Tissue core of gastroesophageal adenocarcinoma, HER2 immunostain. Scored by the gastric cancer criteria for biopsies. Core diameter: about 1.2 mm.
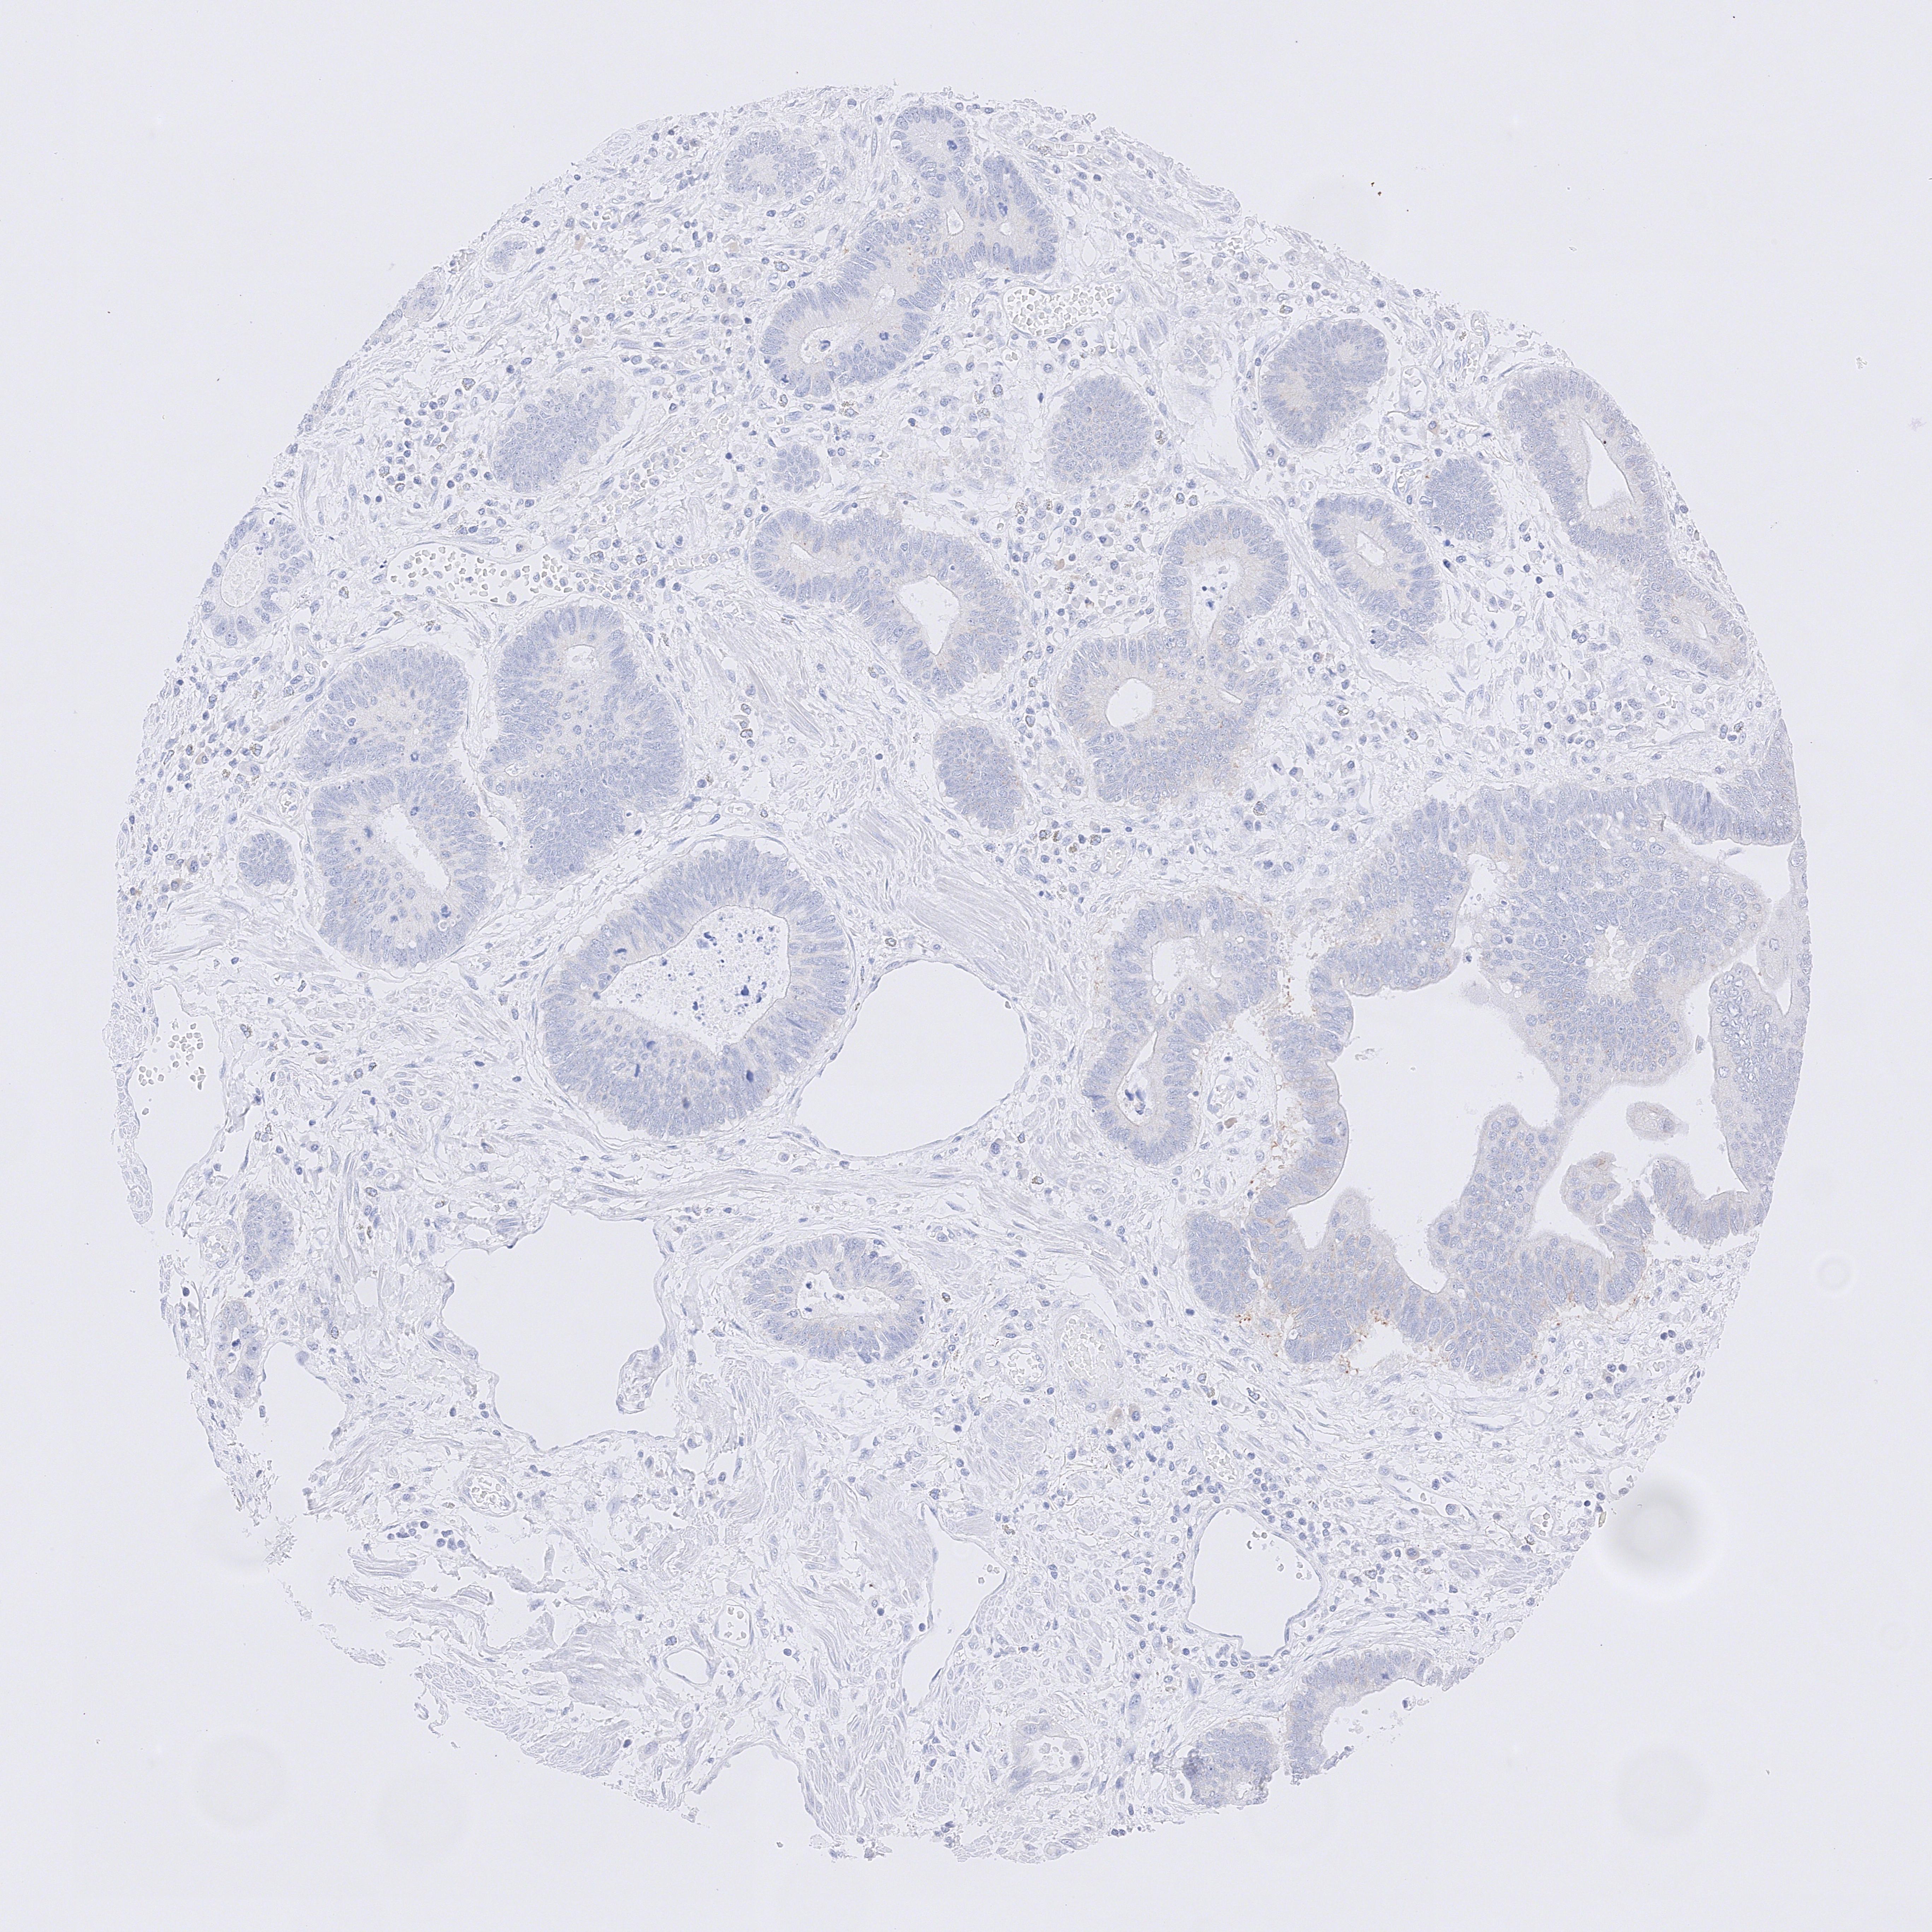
HER2 status: negative